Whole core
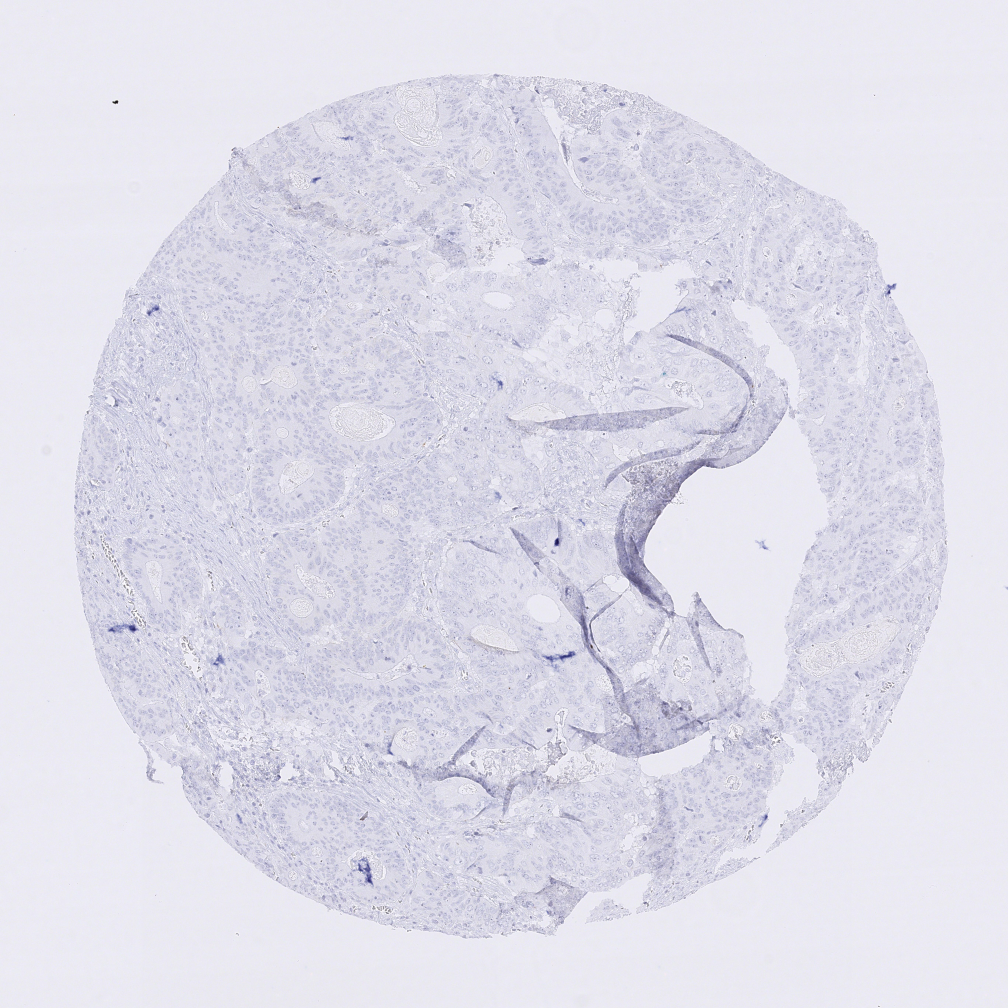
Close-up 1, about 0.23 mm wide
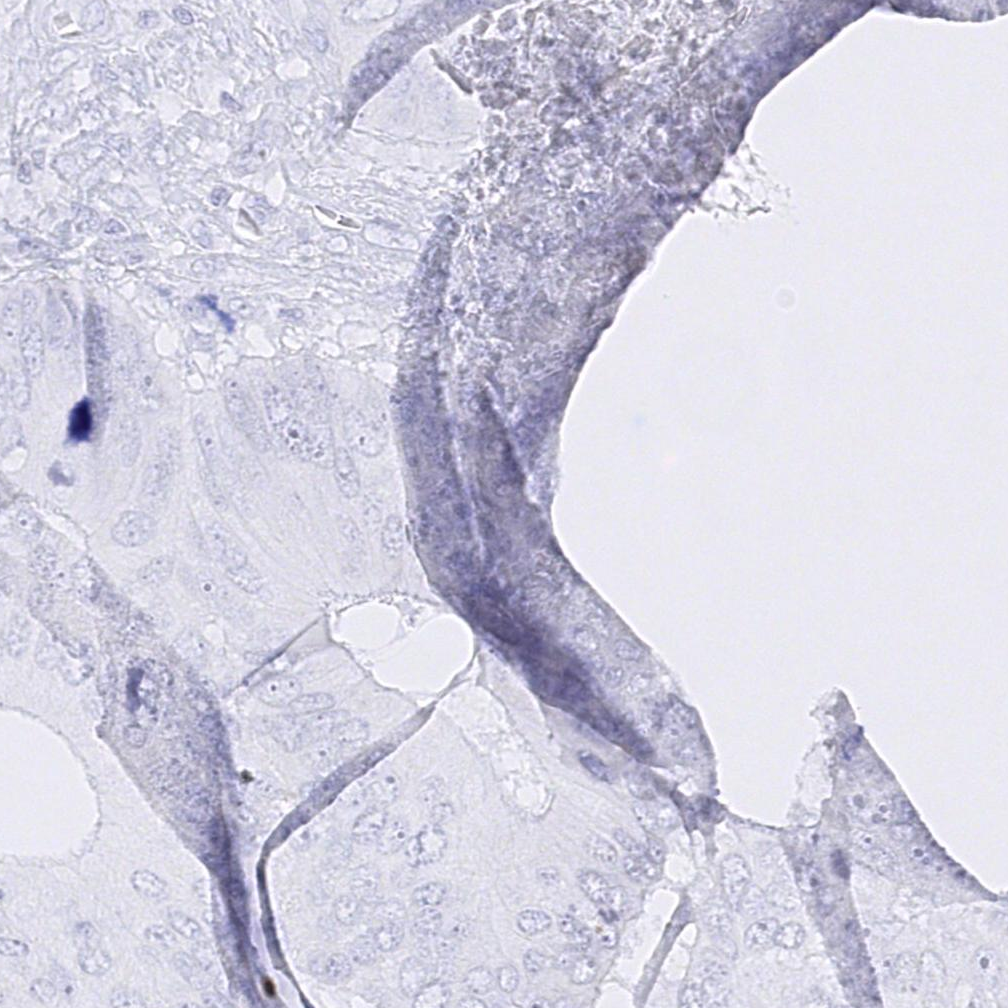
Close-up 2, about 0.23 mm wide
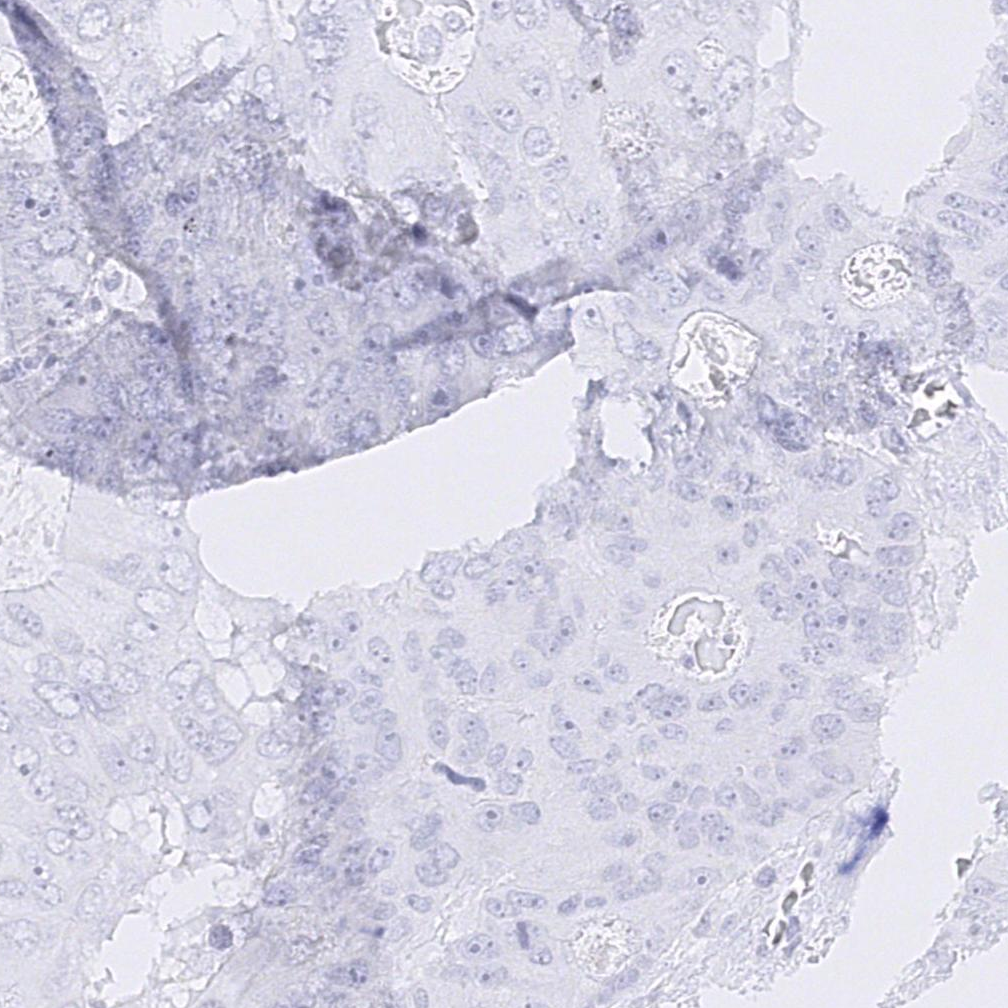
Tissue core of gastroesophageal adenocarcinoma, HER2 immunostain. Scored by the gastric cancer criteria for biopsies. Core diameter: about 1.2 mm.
IHC score: 0
Interpretation: negative